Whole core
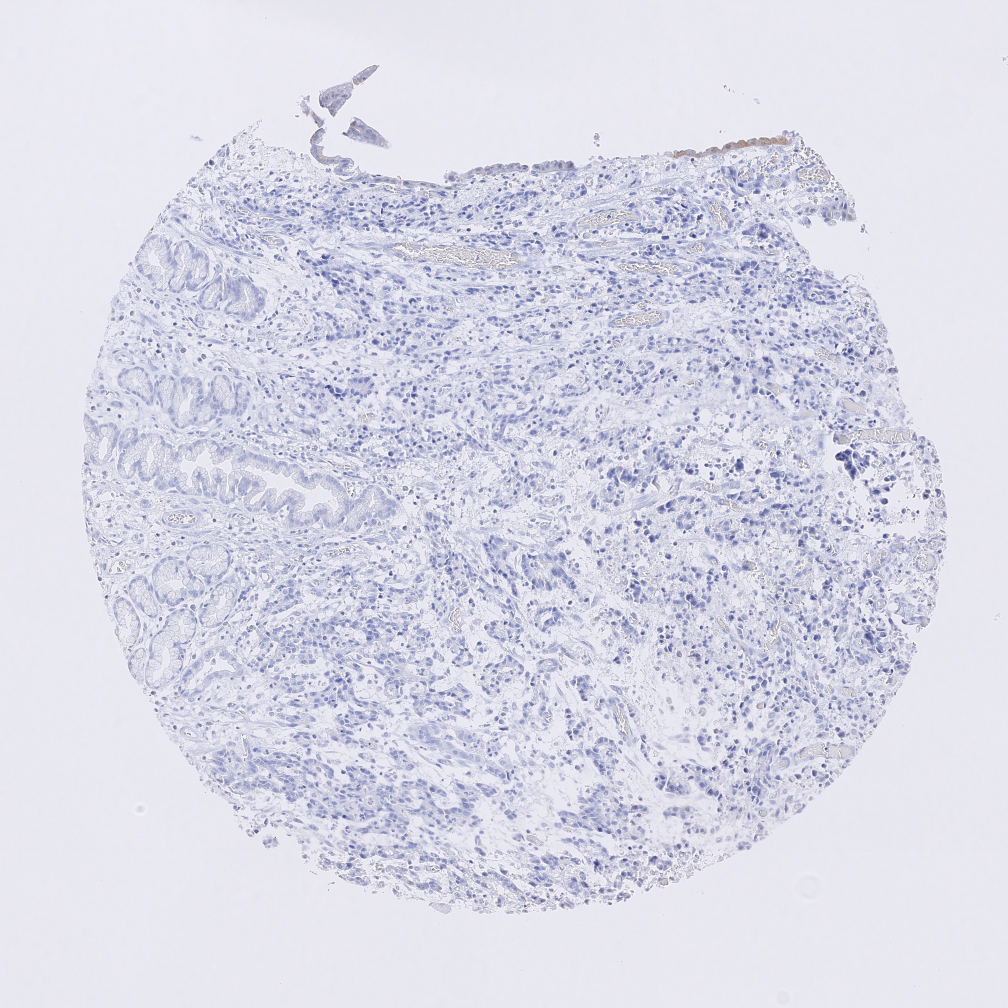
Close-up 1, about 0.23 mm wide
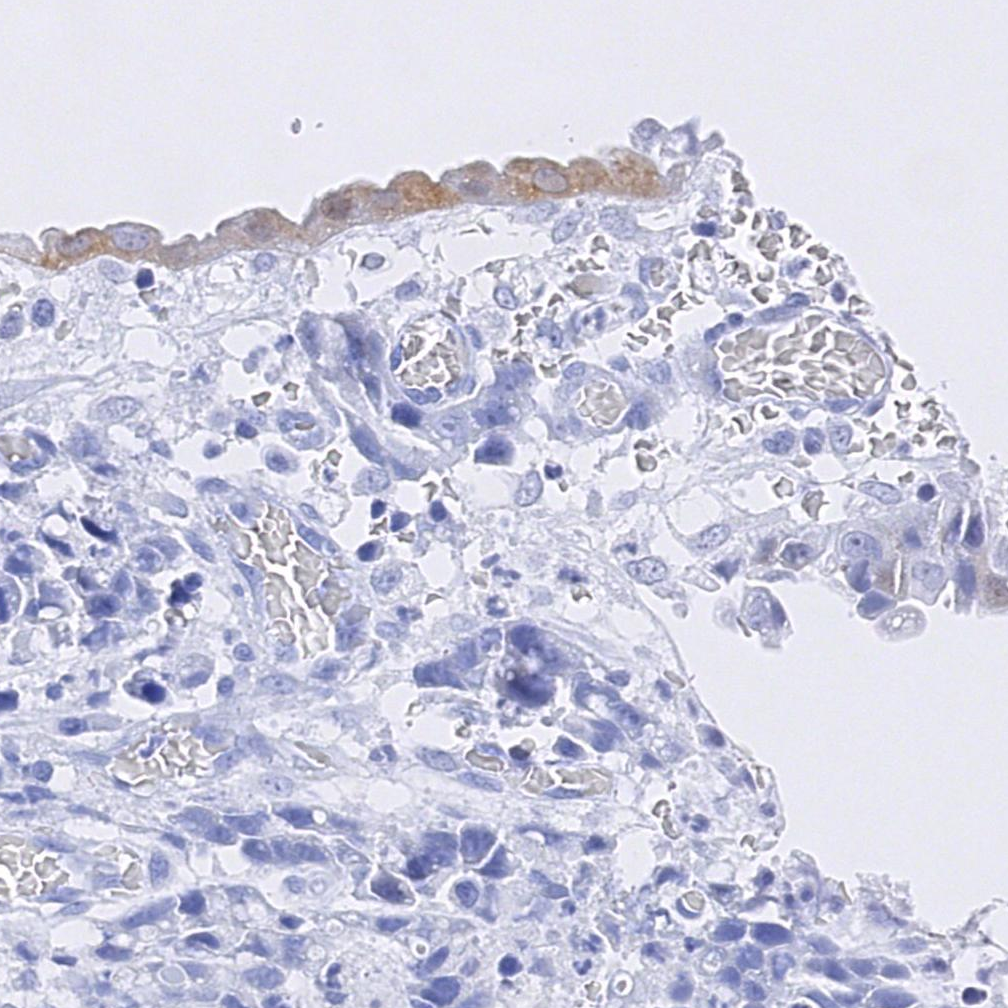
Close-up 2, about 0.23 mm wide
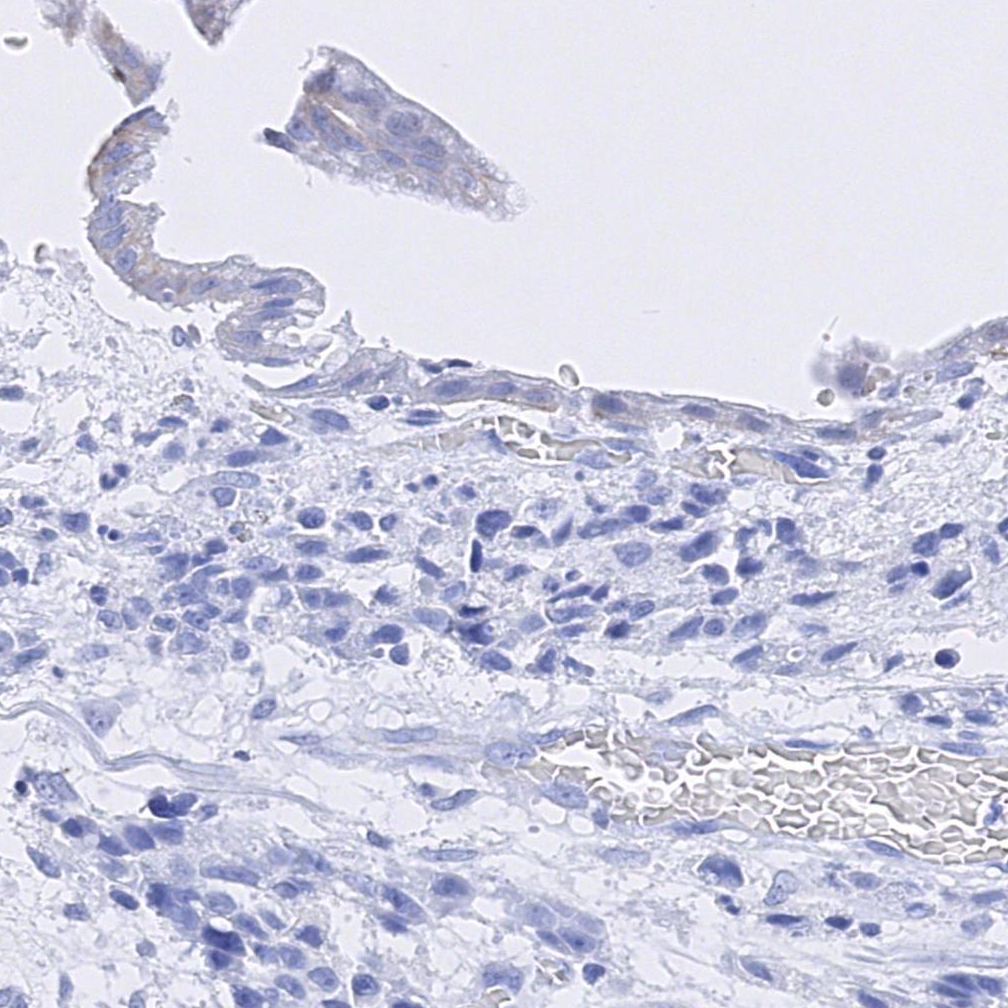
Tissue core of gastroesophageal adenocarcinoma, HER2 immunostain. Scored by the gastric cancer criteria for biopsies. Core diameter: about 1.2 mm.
{"her2_ihc_score": "0", "interpretation": "negative"}